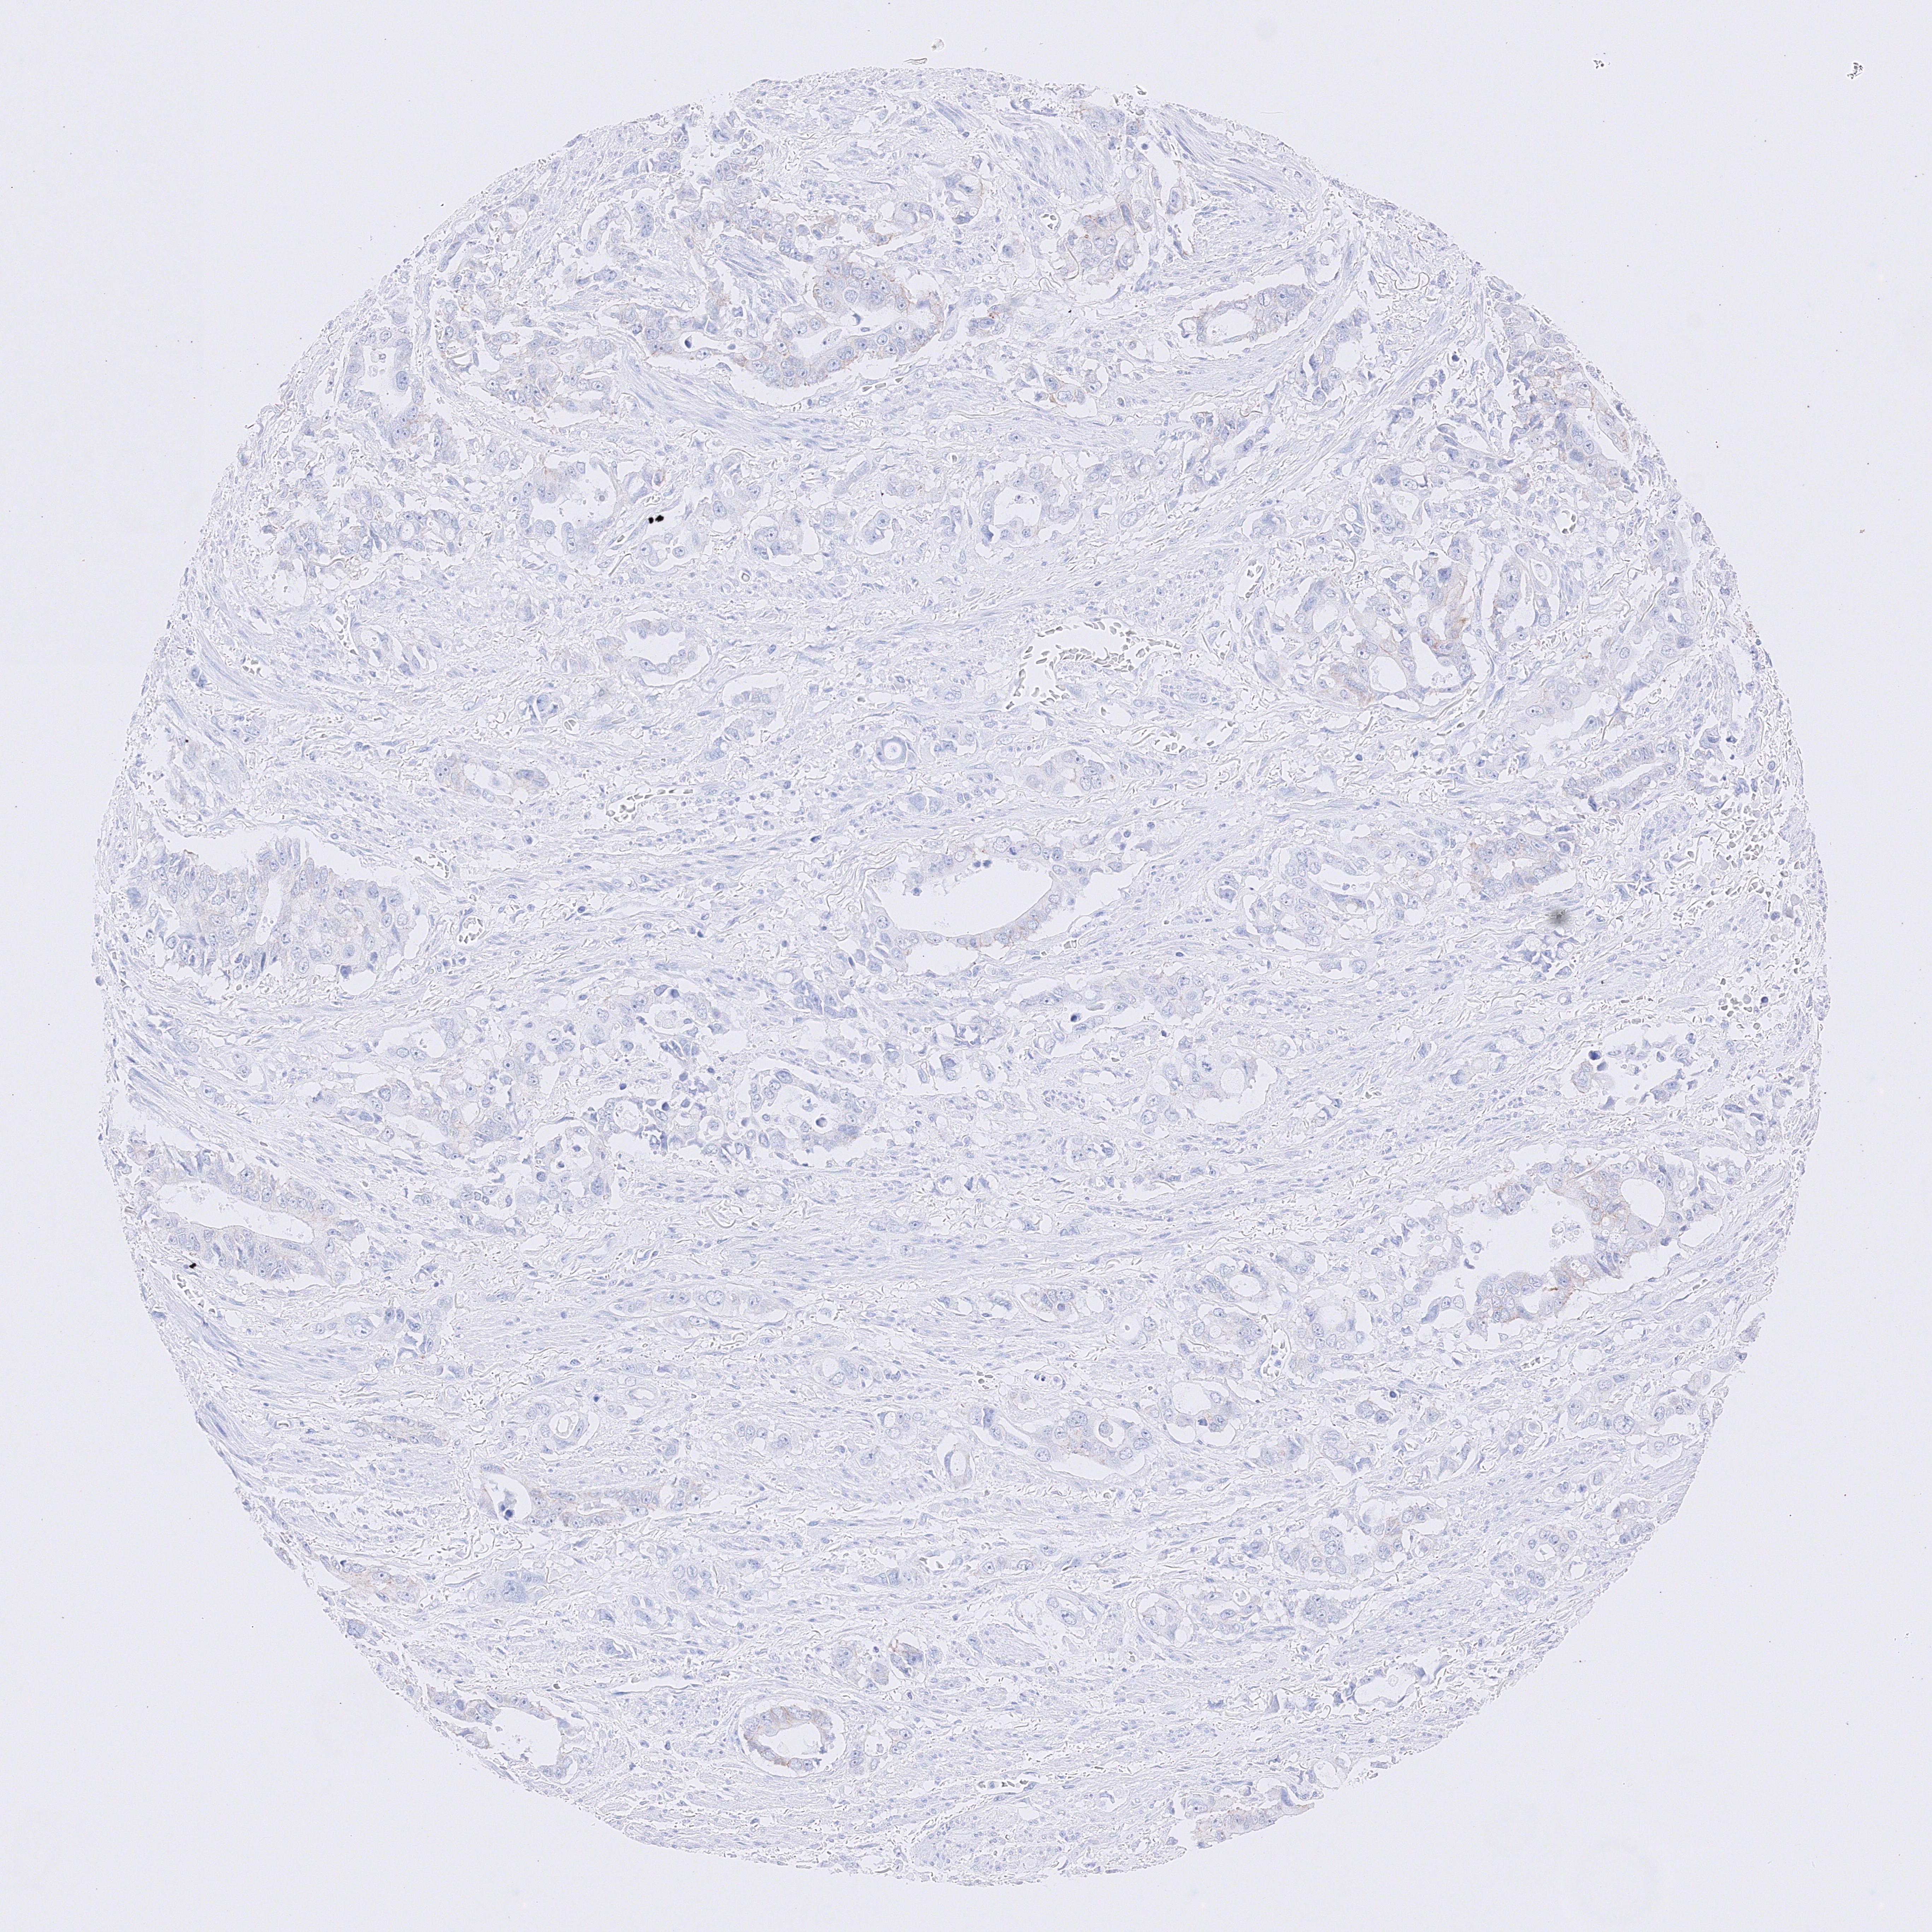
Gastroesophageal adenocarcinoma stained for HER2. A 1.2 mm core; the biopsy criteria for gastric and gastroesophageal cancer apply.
IHC score: 0 (negative).